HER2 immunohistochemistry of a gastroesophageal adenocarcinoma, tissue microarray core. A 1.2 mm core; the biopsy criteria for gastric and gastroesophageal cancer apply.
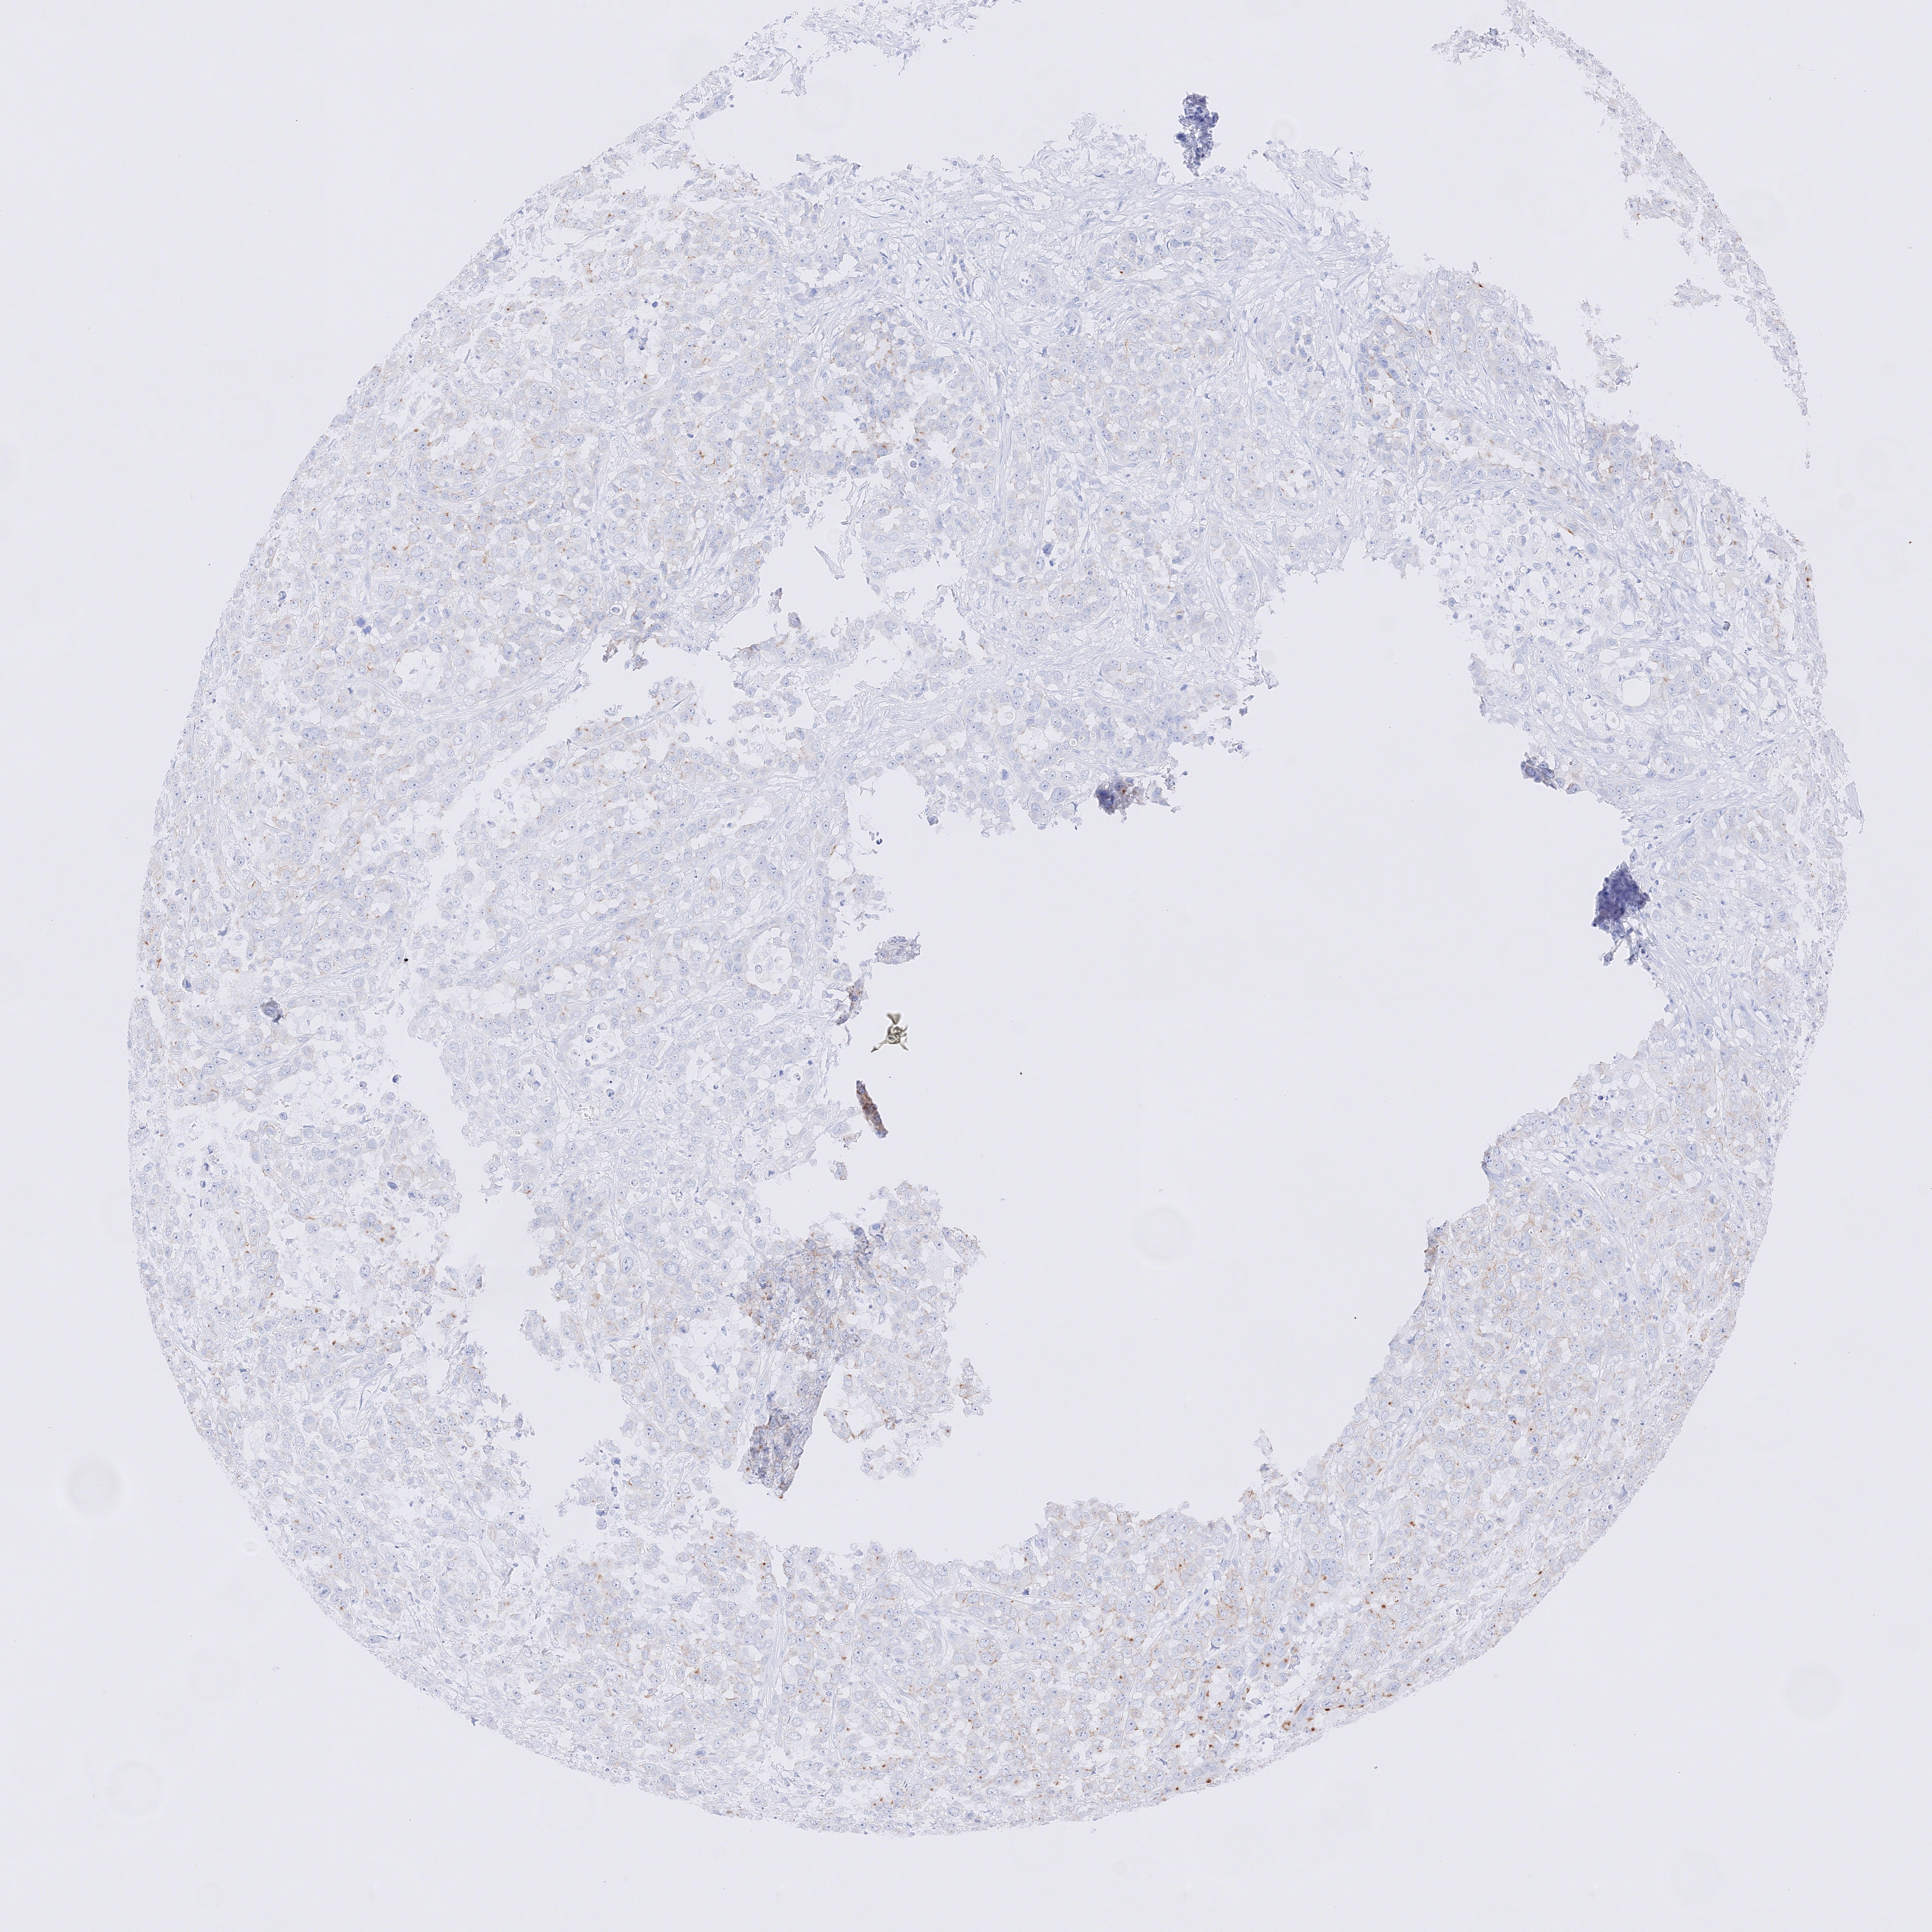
HER2 status: negative.